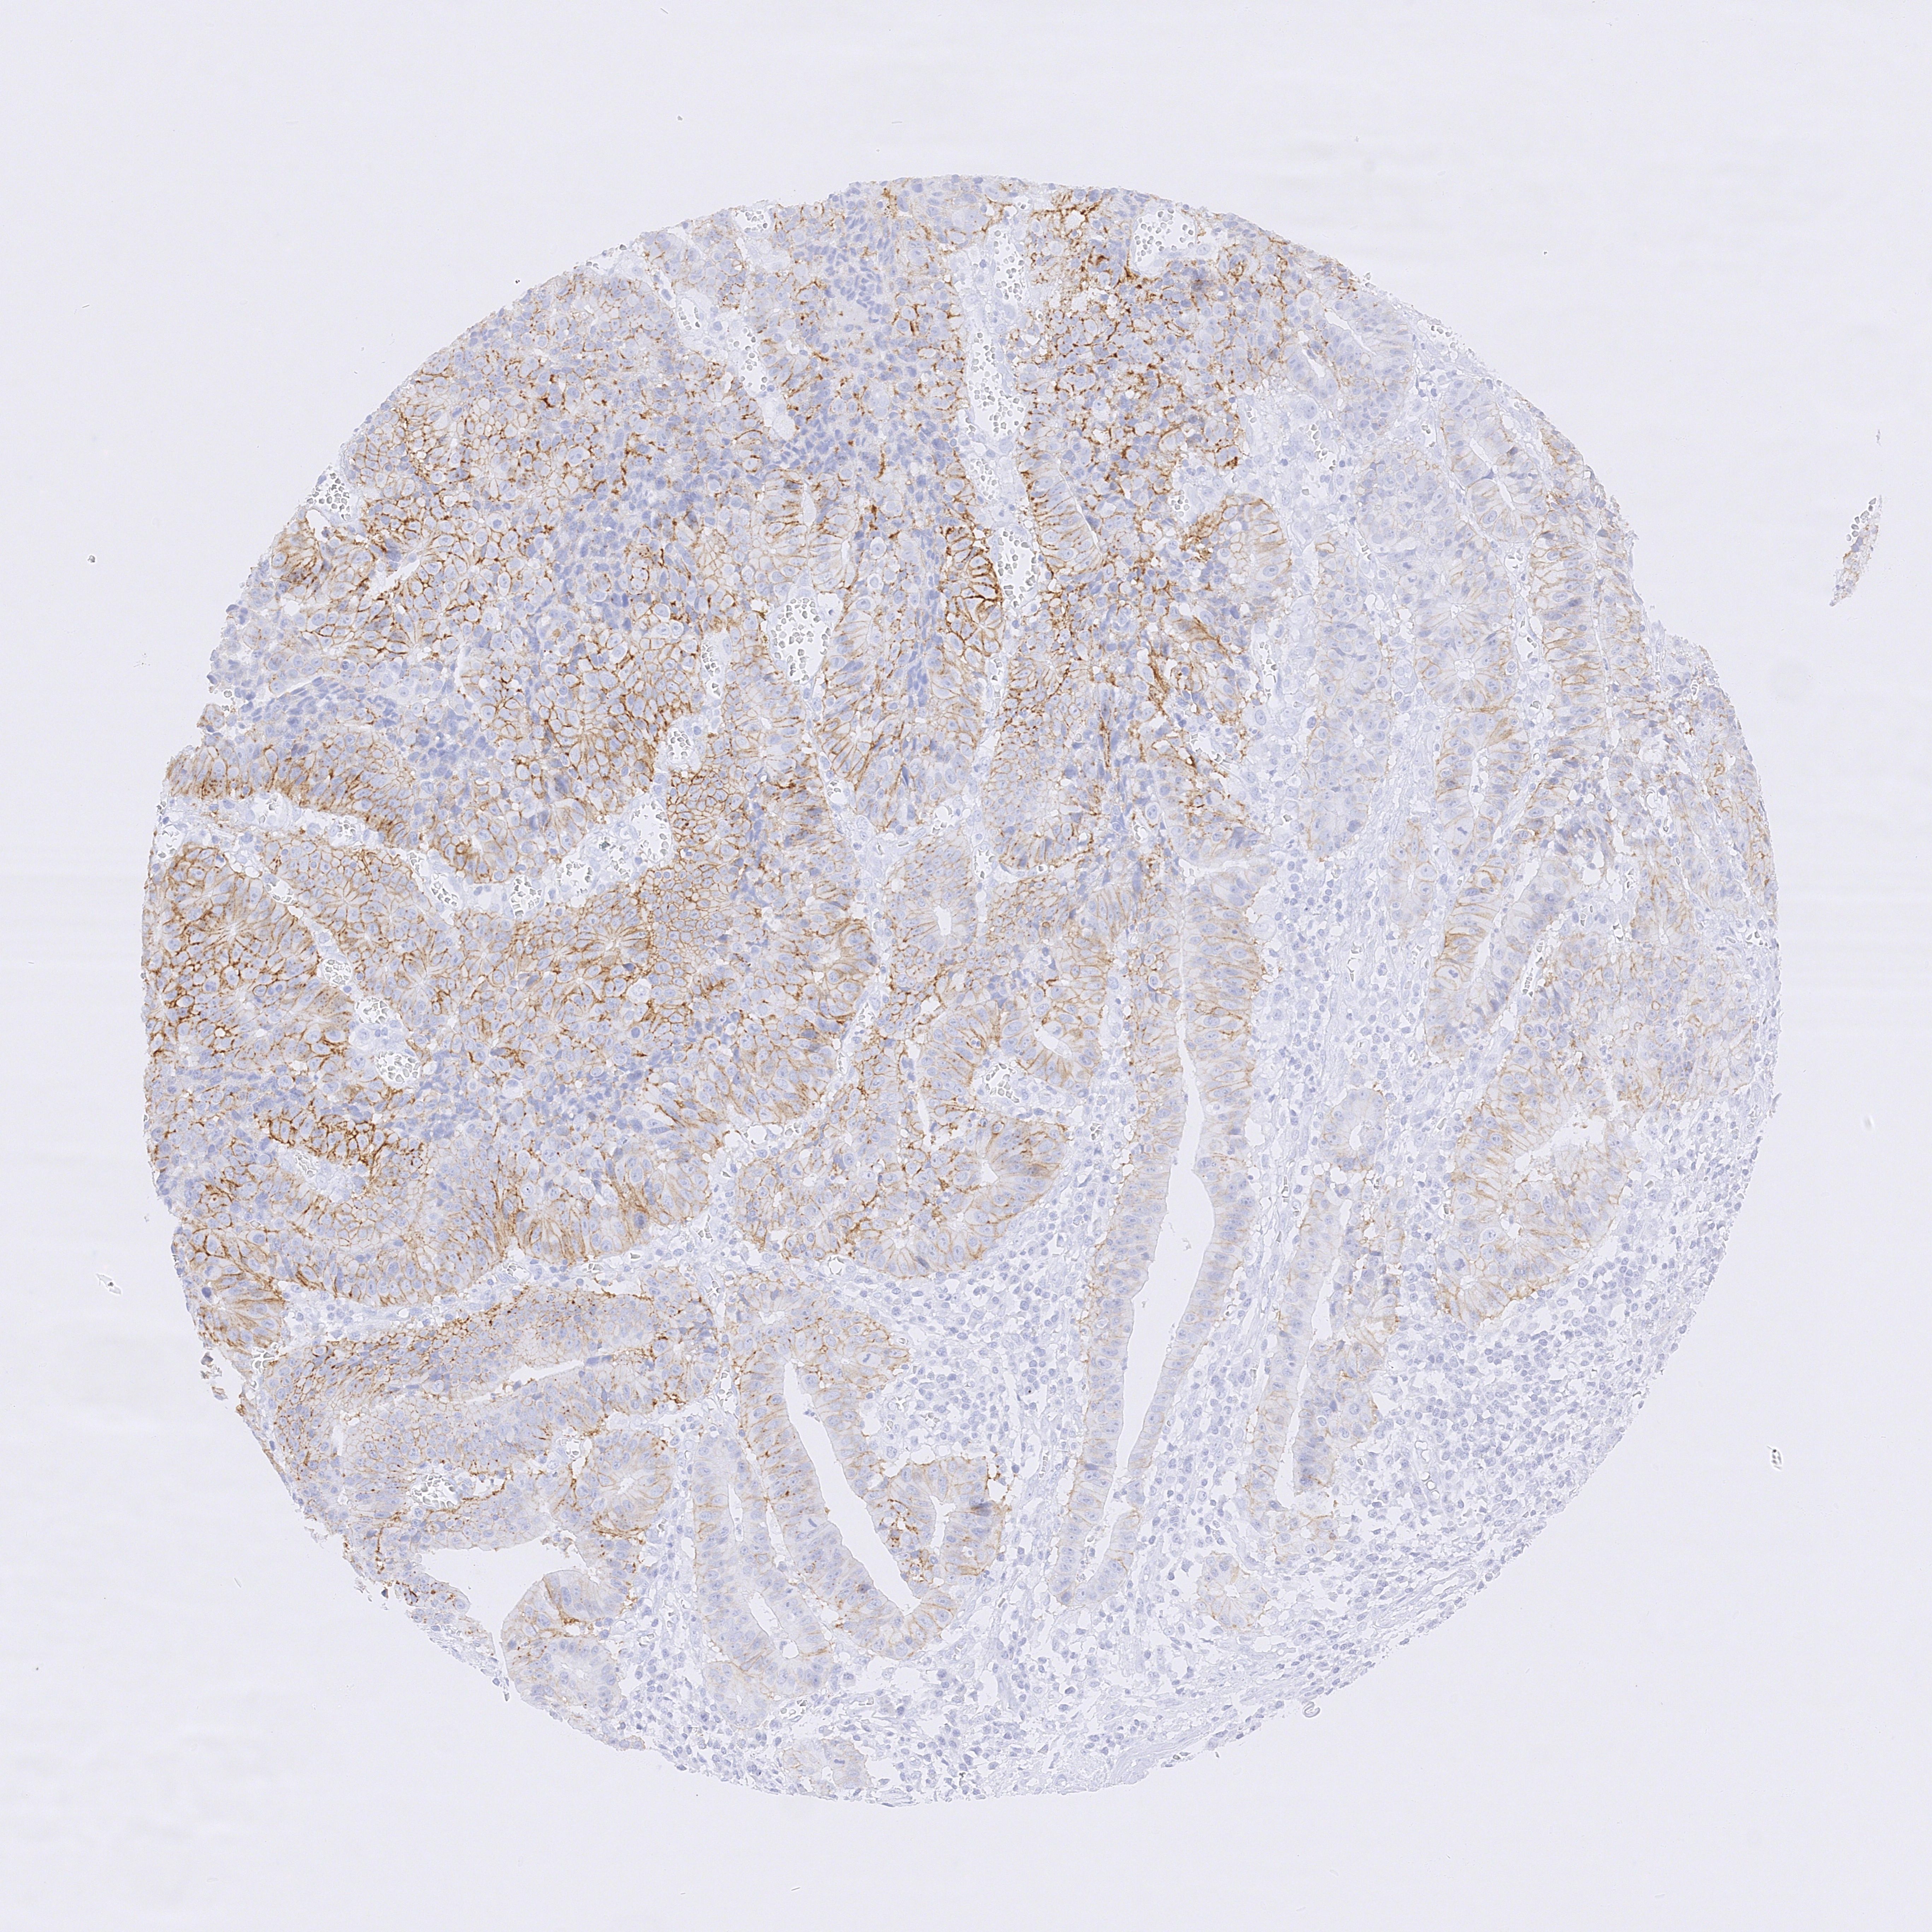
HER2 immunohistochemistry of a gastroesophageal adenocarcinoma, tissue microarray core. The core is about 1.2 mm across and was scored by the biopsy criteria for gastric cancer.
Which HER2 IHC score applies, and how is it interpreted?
HER2 IHC score: 2+ (equivocal).
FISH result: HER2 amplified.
IHC 2+ with this result gives a final HER2 status of positive.